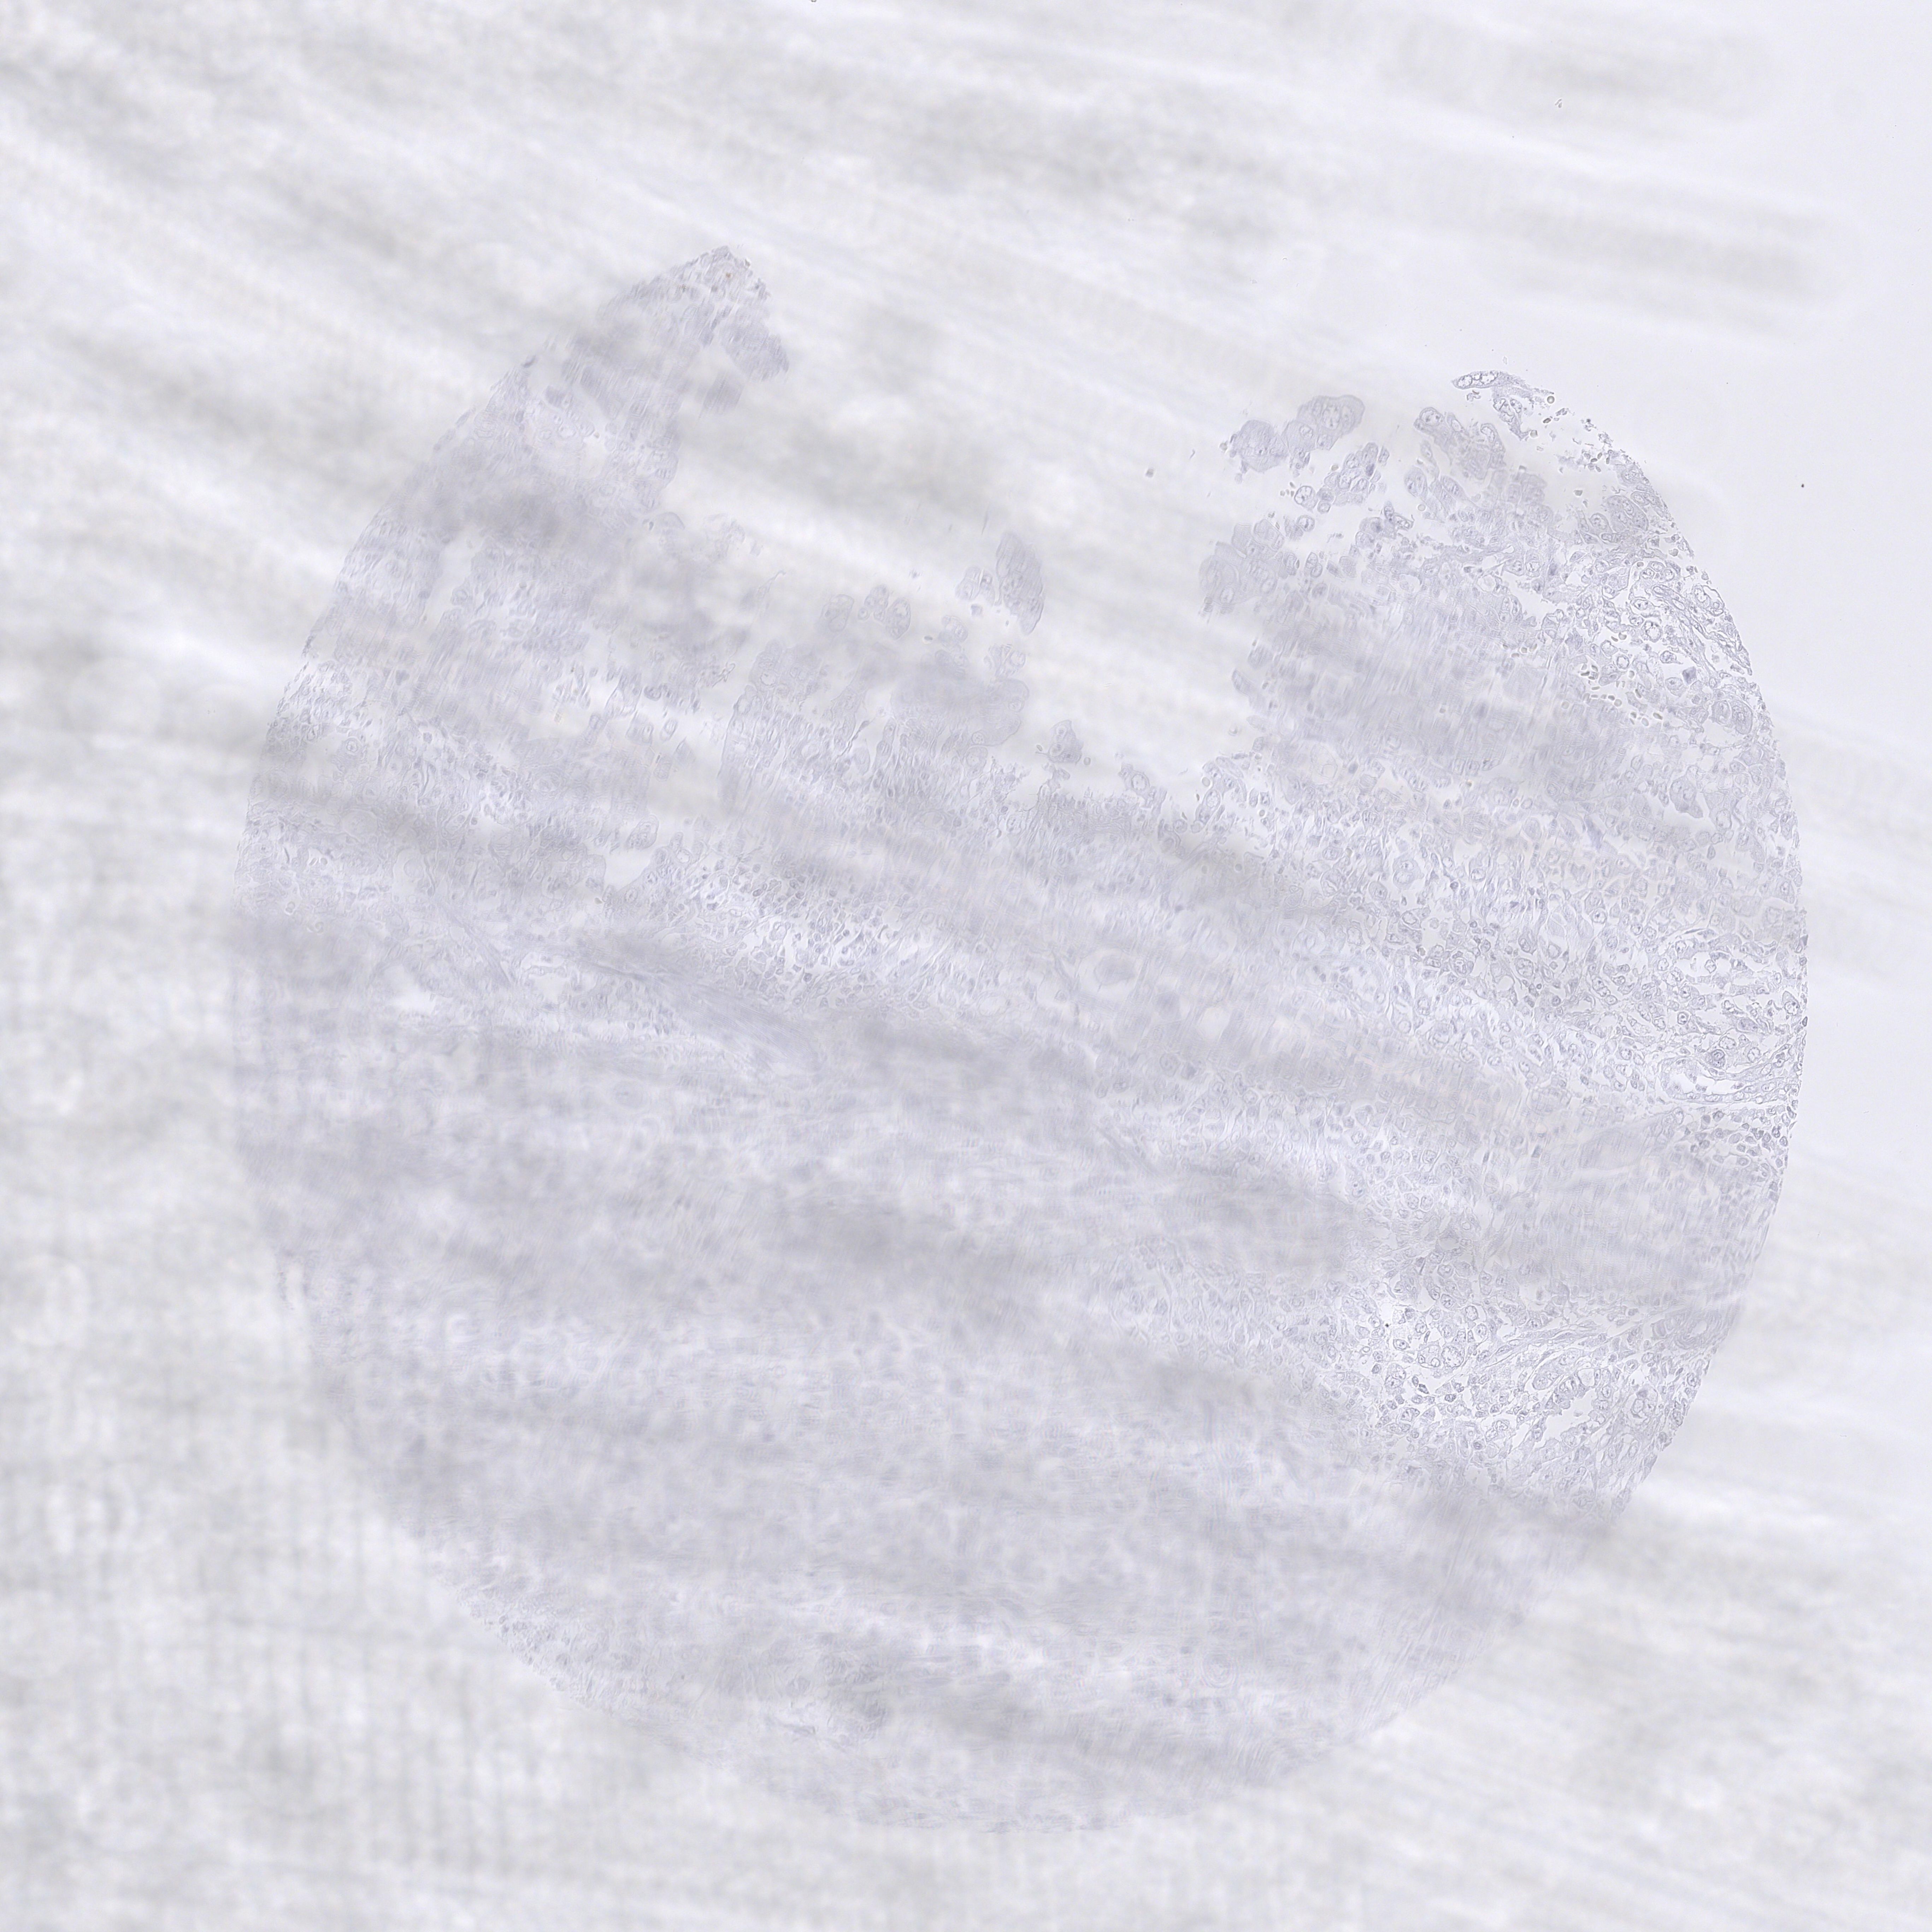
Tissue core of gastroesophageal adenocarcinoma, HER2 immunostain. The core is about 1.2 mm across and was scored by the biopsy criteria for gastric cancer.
HER2 IHC score: 0
Interpretation: negative